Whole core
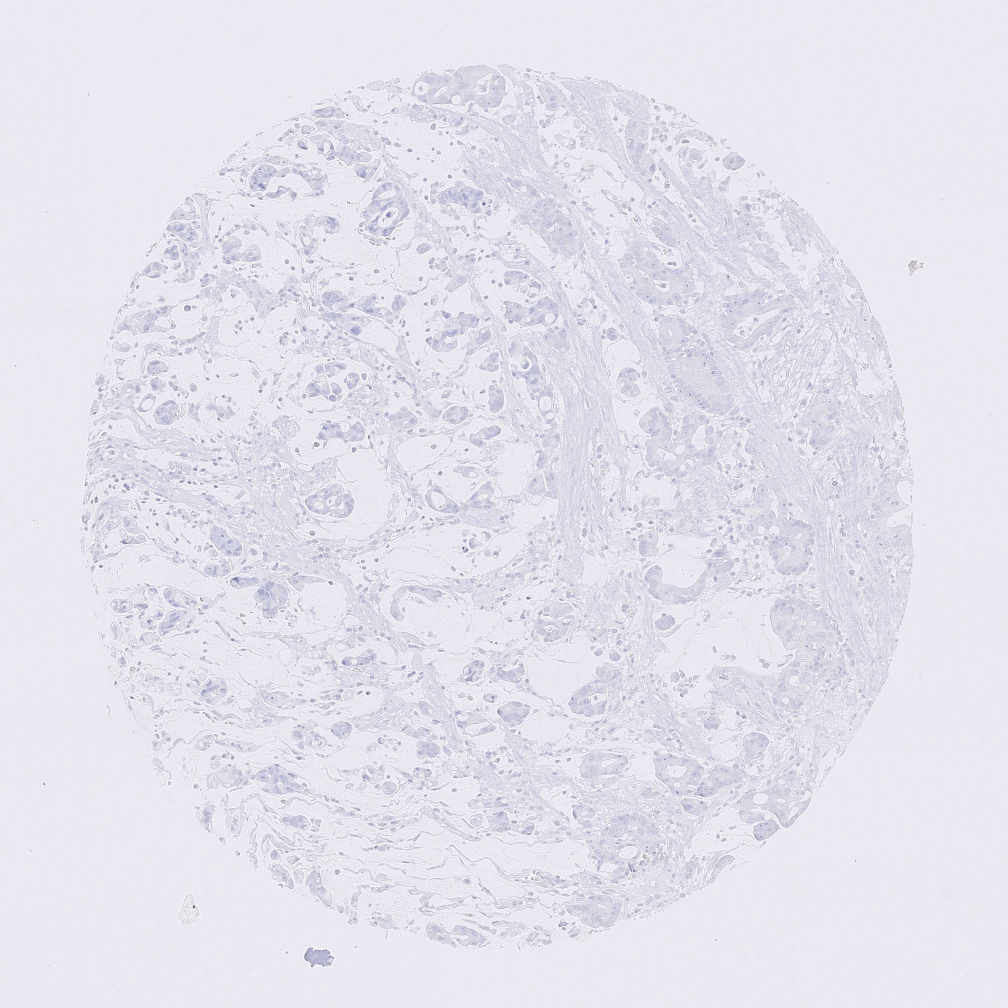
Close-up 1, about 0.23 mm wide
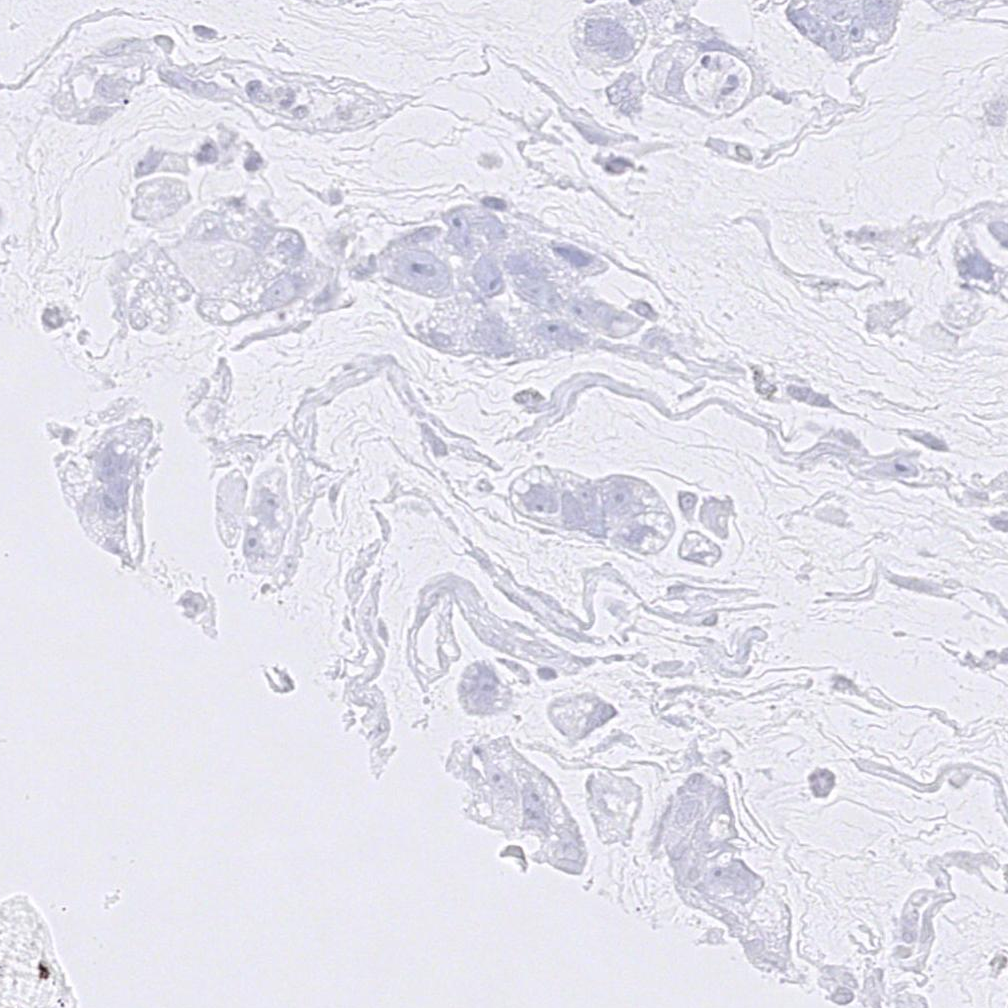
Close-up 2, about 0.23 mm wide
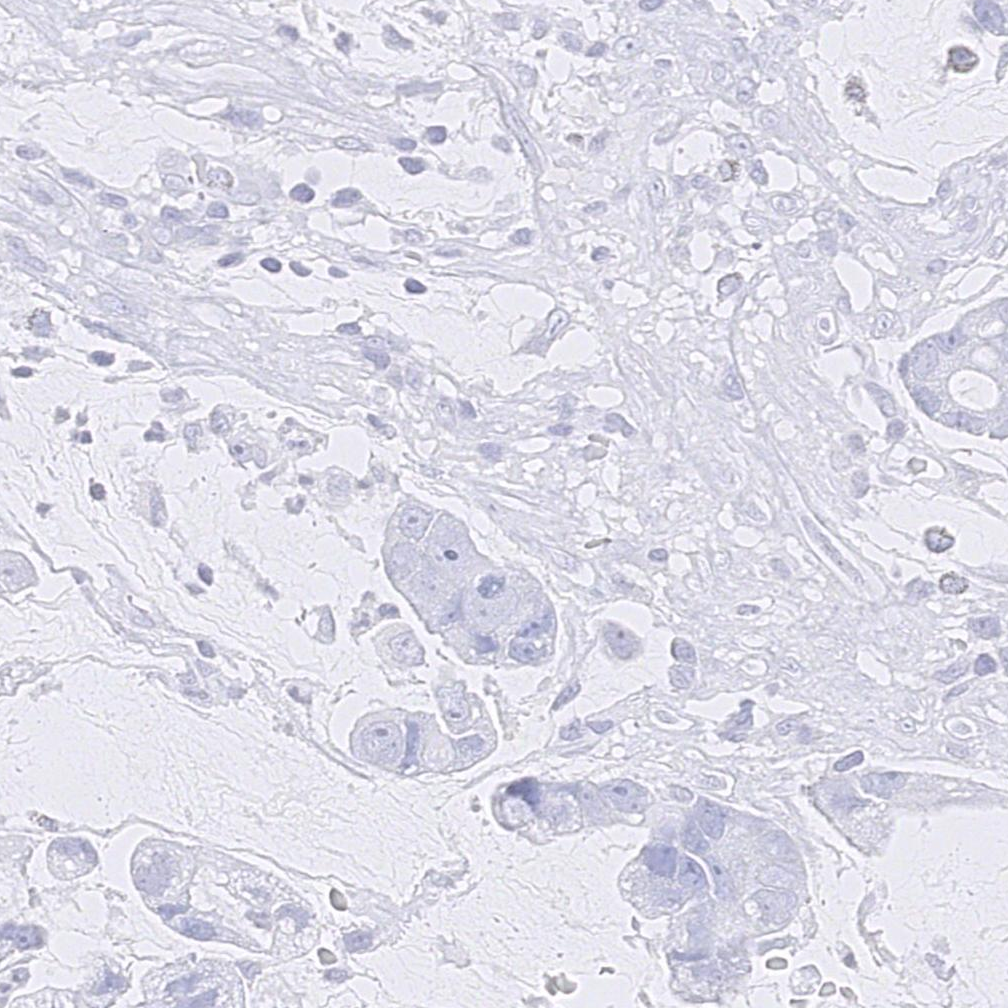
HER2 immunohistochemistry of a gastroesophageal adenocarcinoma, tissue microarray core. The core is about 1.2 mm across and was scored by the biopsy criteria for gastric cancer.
HER2 score 0, negative.